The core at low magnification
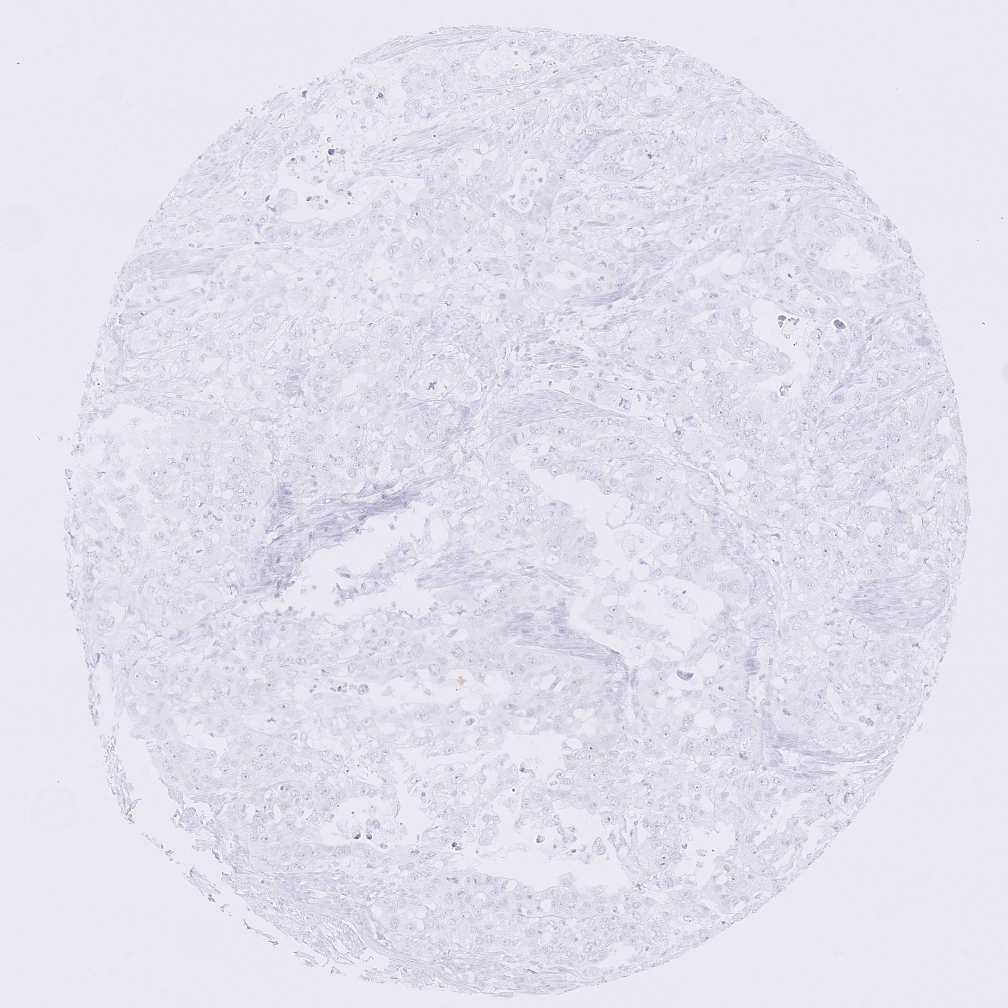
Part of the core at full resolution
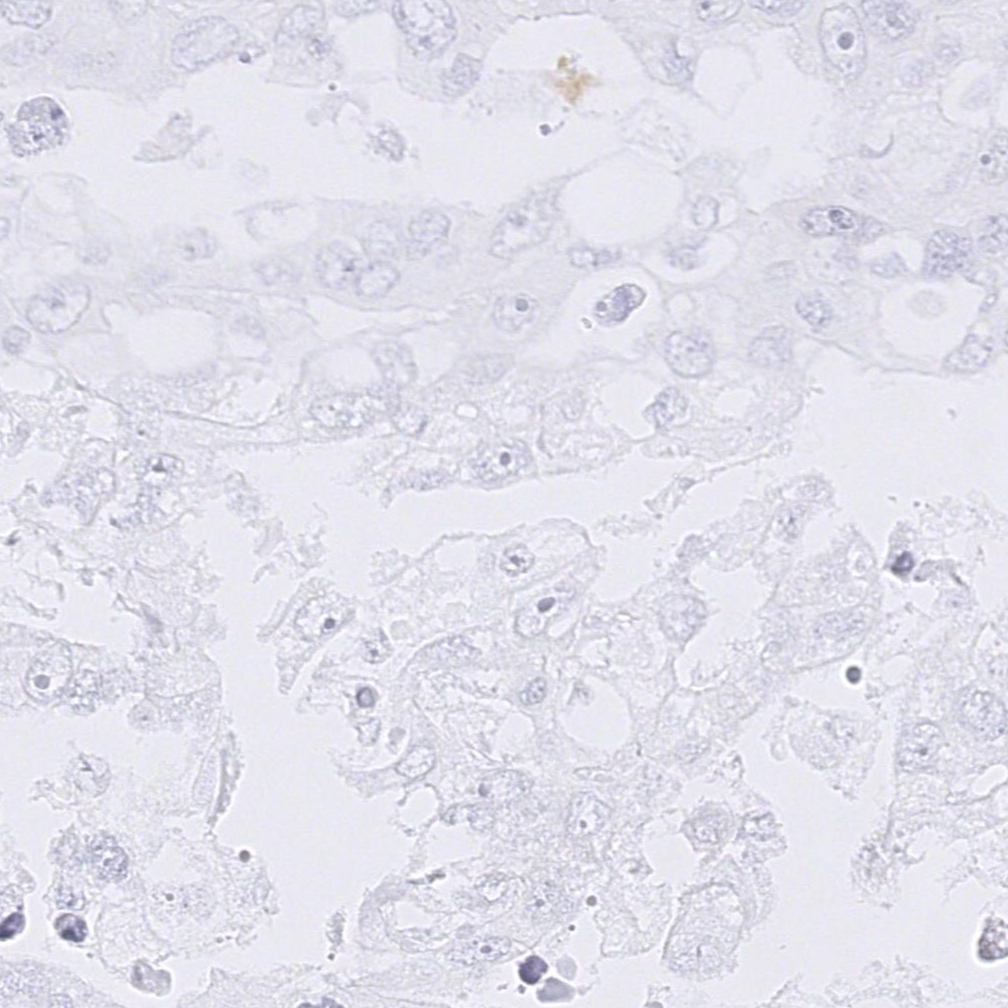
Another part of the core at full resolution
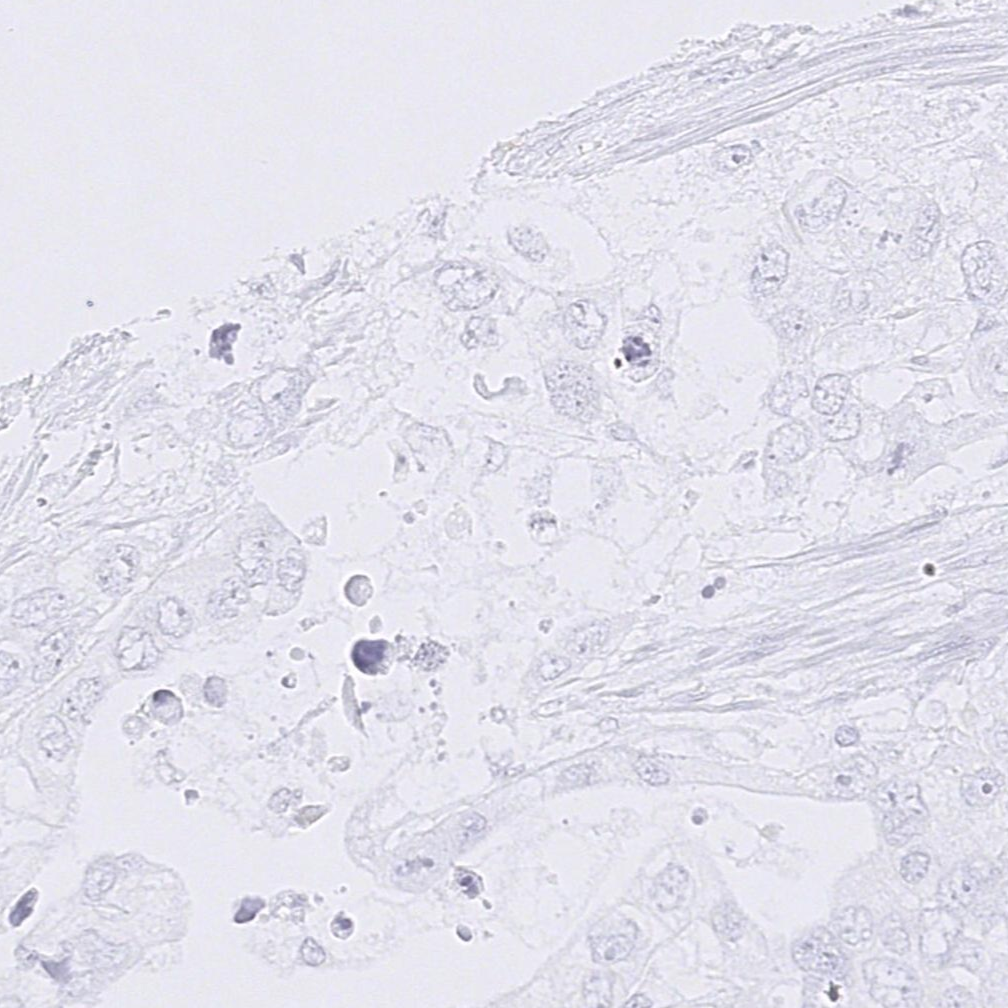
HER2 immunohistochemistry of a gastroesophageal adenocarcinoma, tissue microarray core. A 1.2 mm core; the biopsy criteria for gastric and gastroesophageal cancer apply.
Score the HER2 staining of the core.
Score 0, which is negative.